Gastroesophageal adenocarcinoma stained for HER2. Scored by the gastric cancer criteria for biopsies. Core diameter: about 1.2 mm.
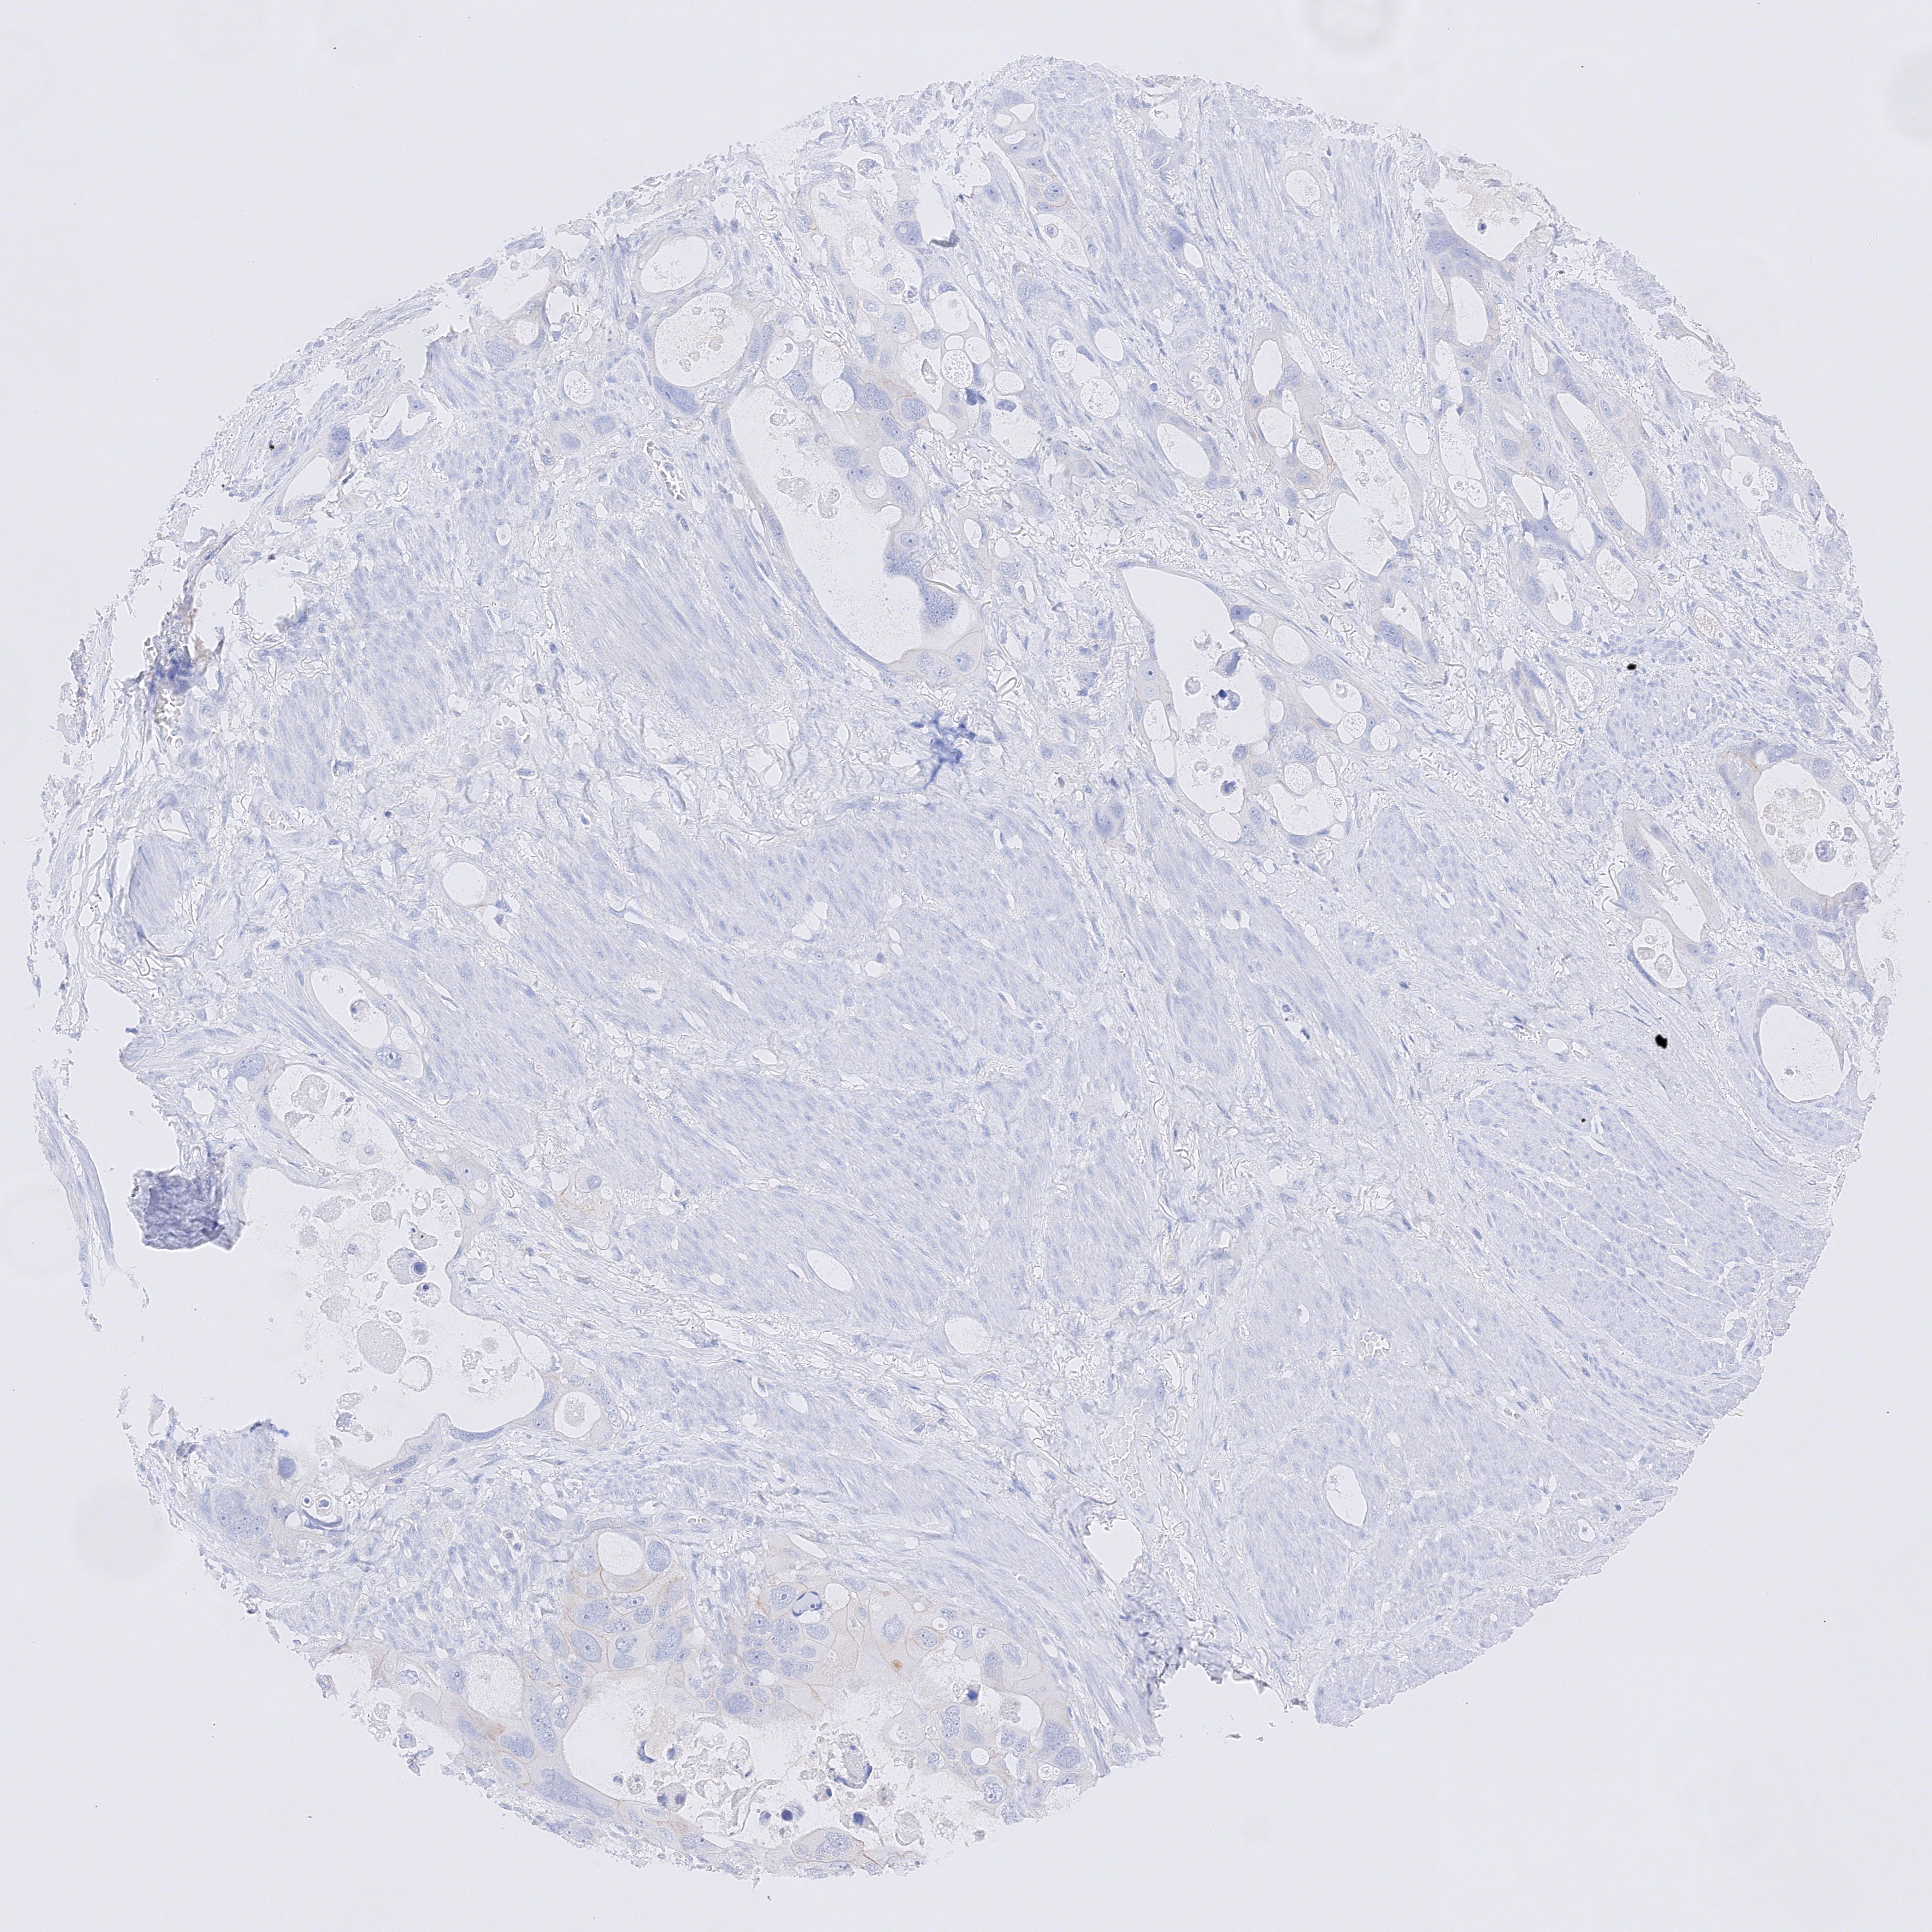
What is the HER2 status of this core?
This core's HER2 status is negative.